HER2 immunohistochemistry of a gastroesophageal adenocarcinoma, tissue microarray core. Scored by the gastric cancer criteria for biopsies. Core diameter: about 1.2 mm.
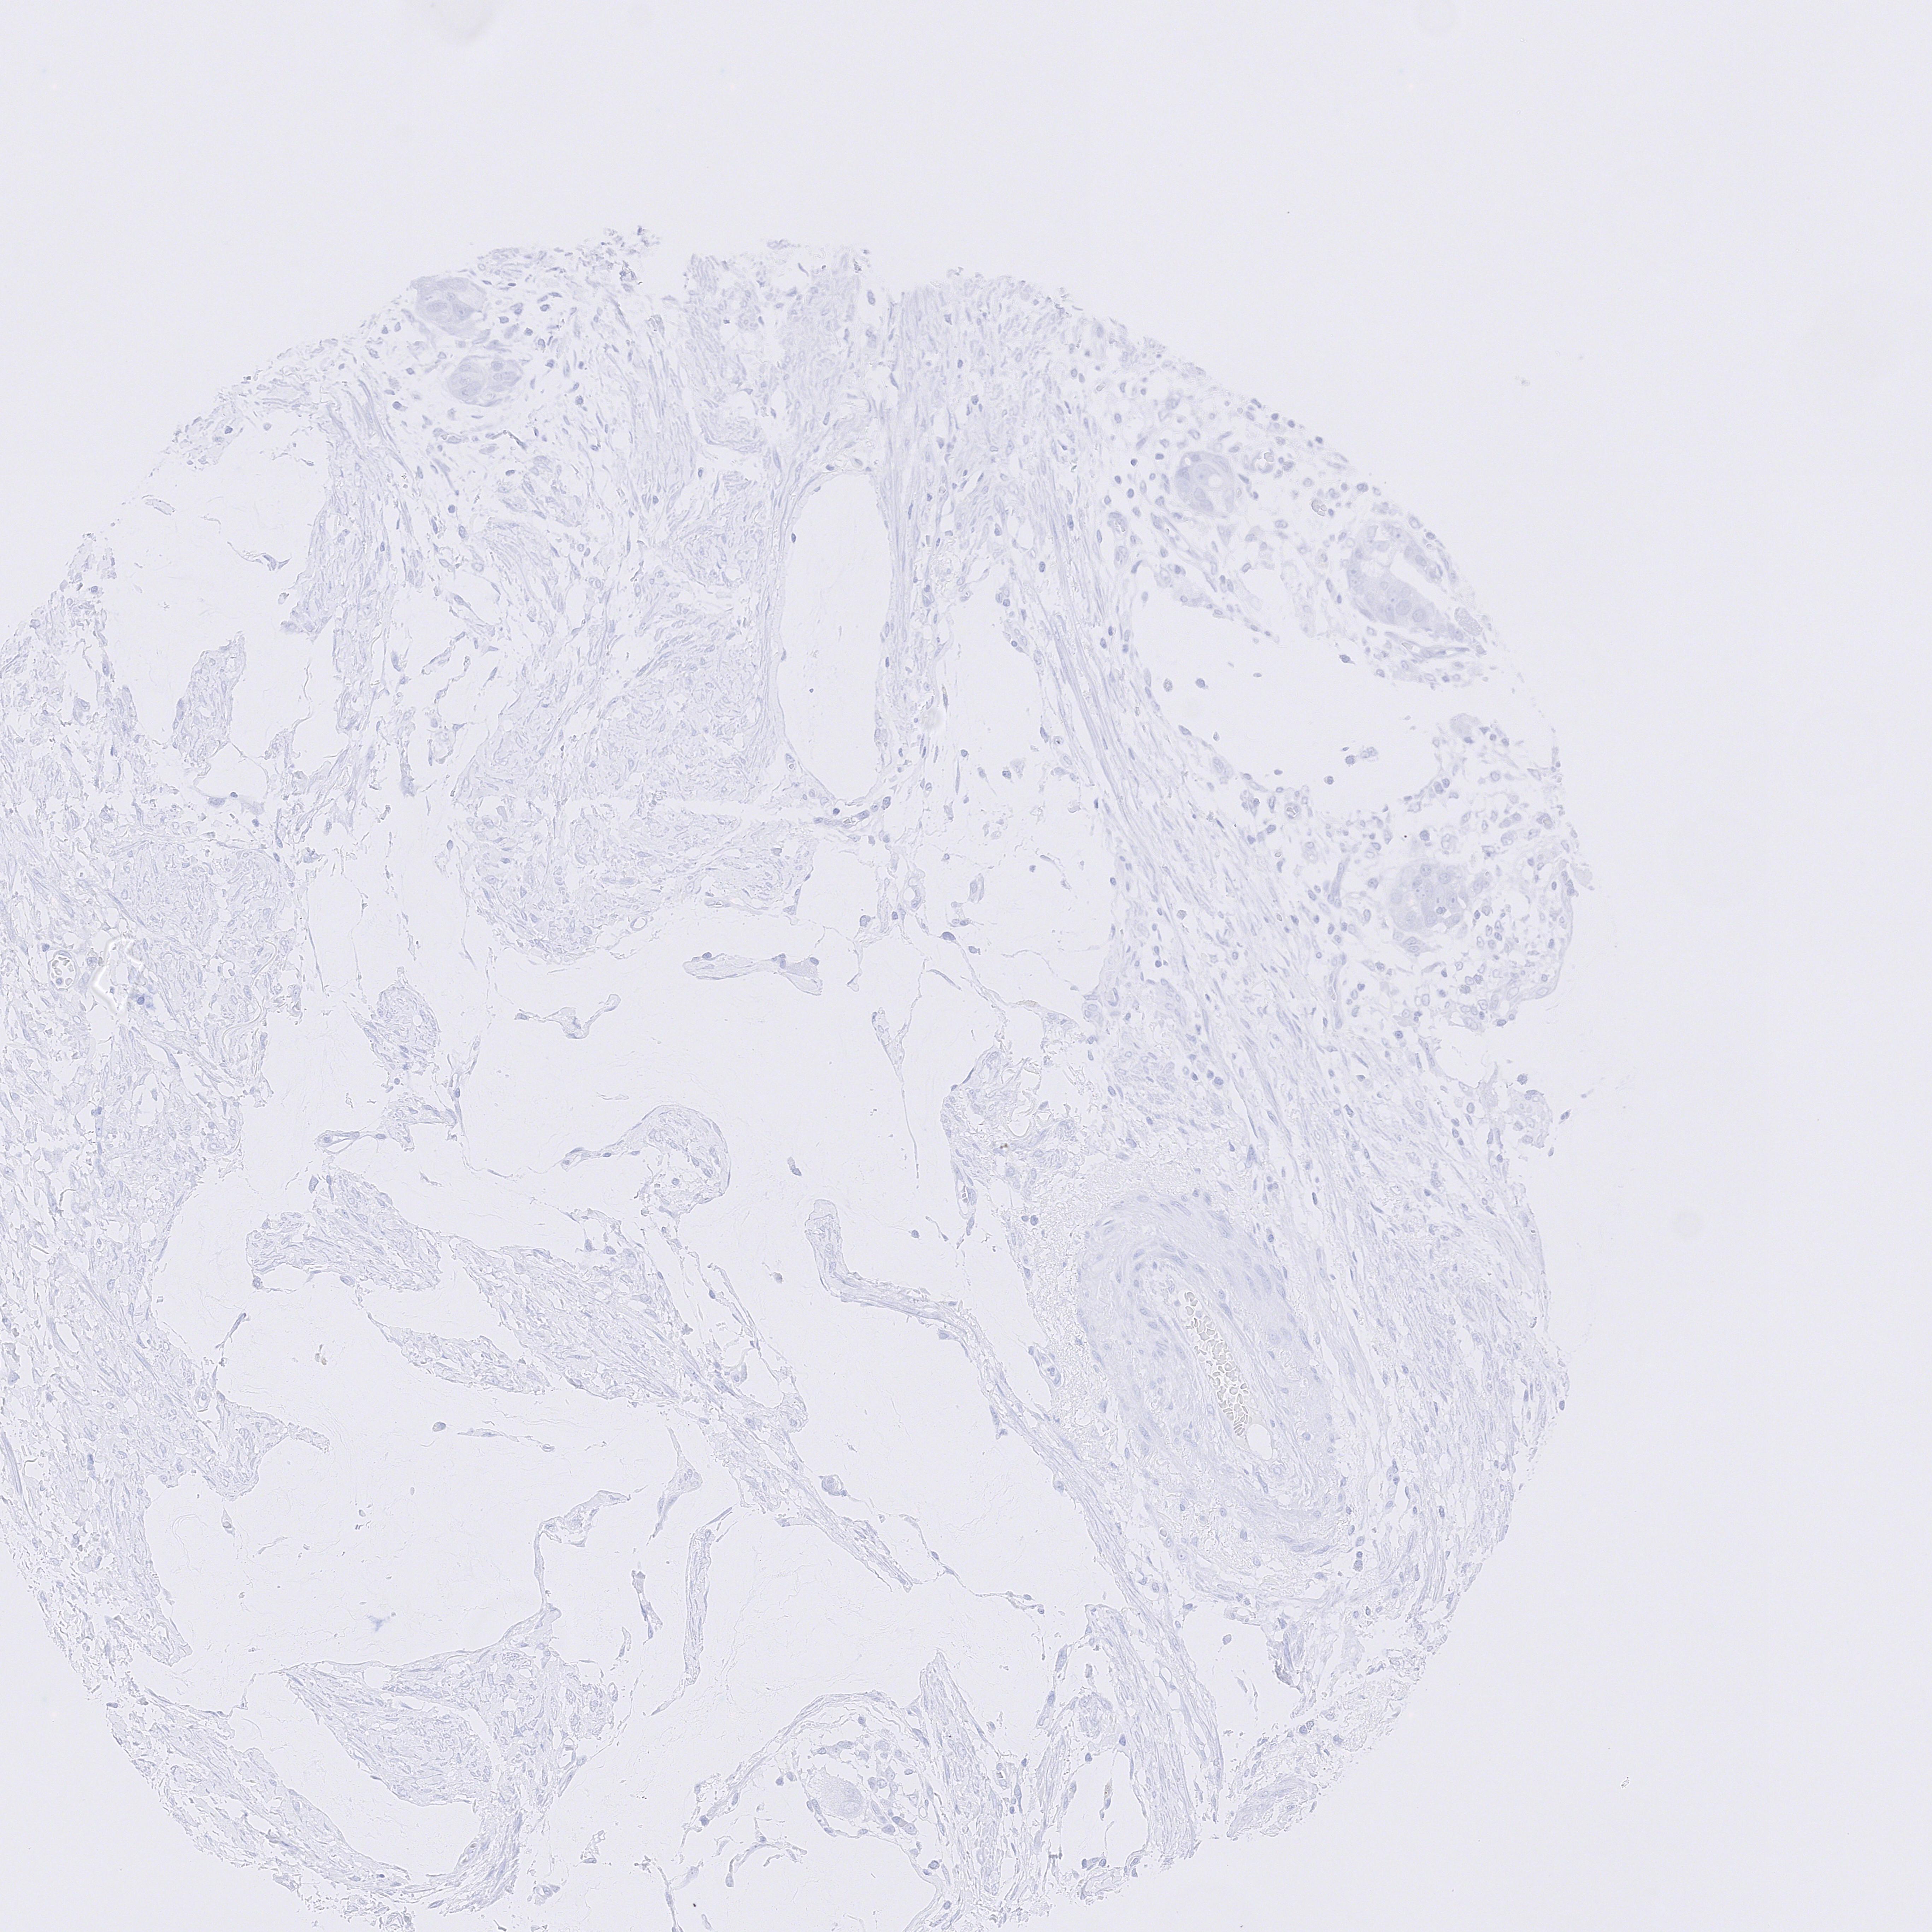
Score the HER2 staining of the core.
HER2 IHC score 0, defined as no membrane staining, or staining in fewer than 5 tumor cells. The result is negative.